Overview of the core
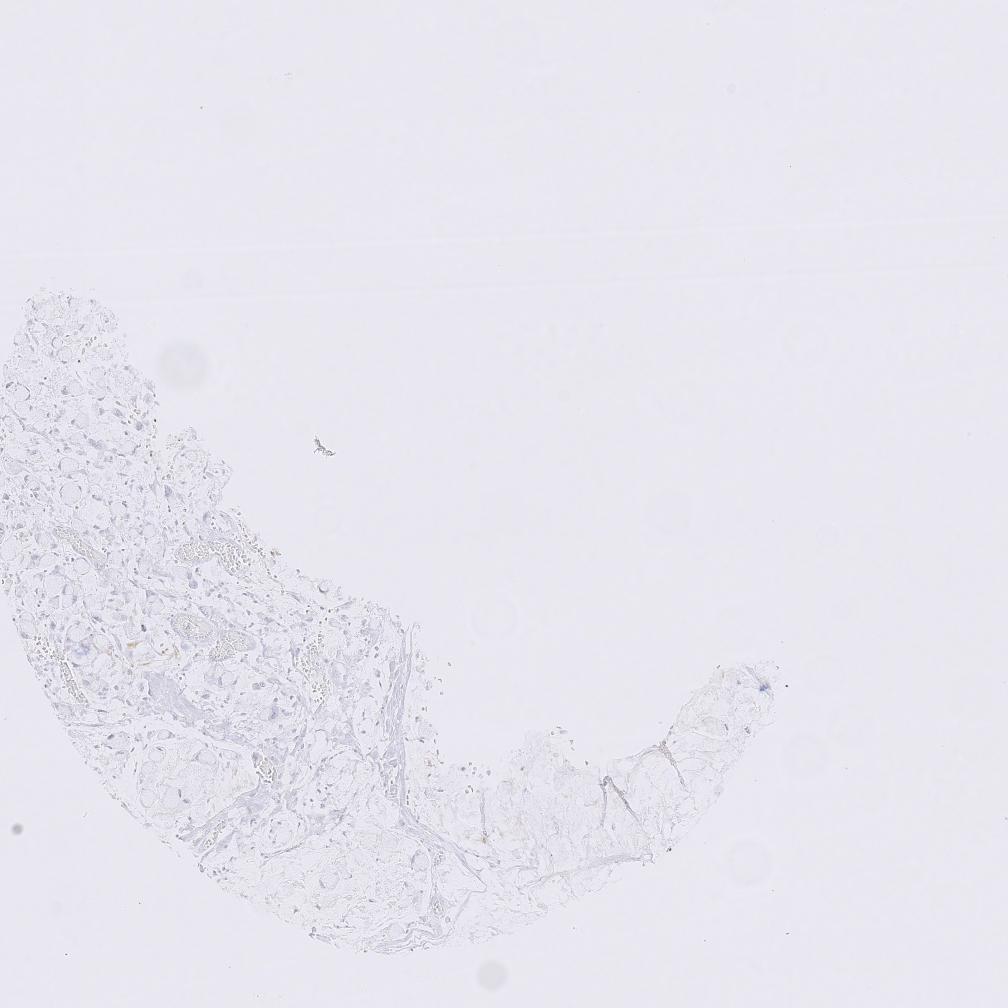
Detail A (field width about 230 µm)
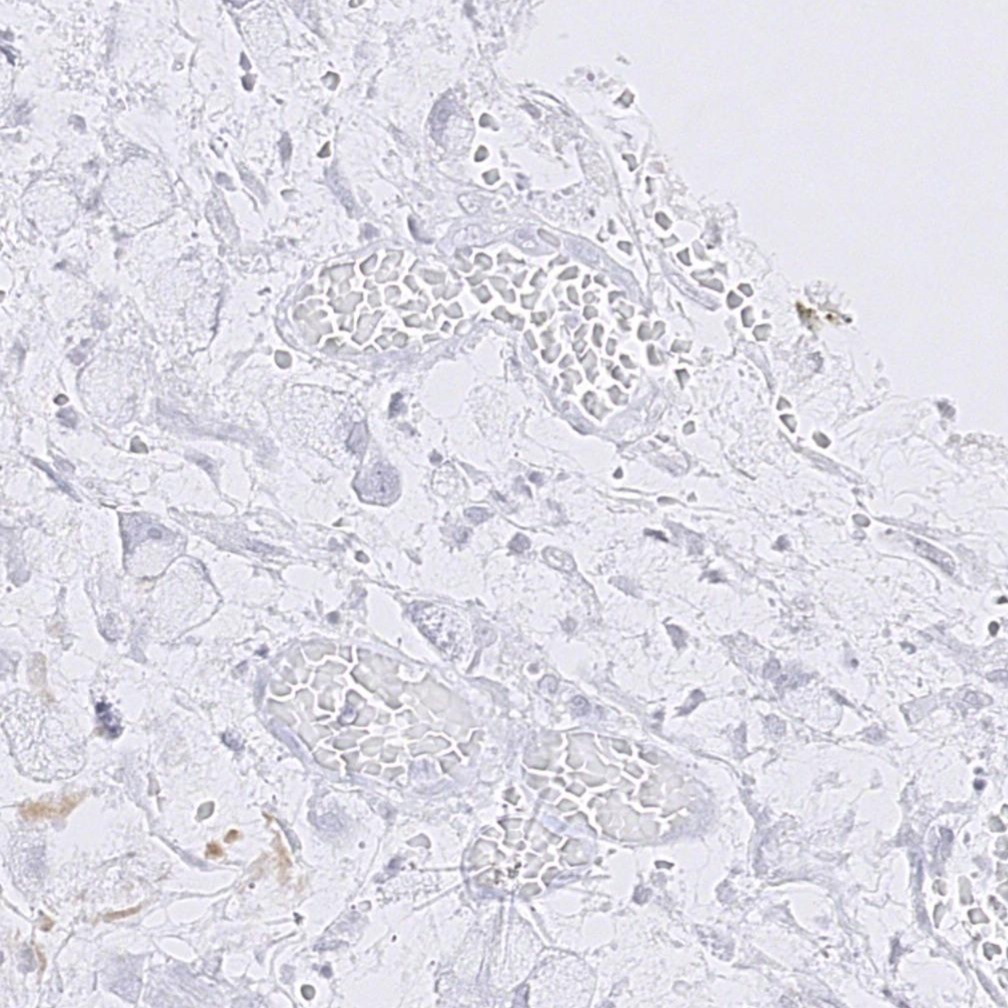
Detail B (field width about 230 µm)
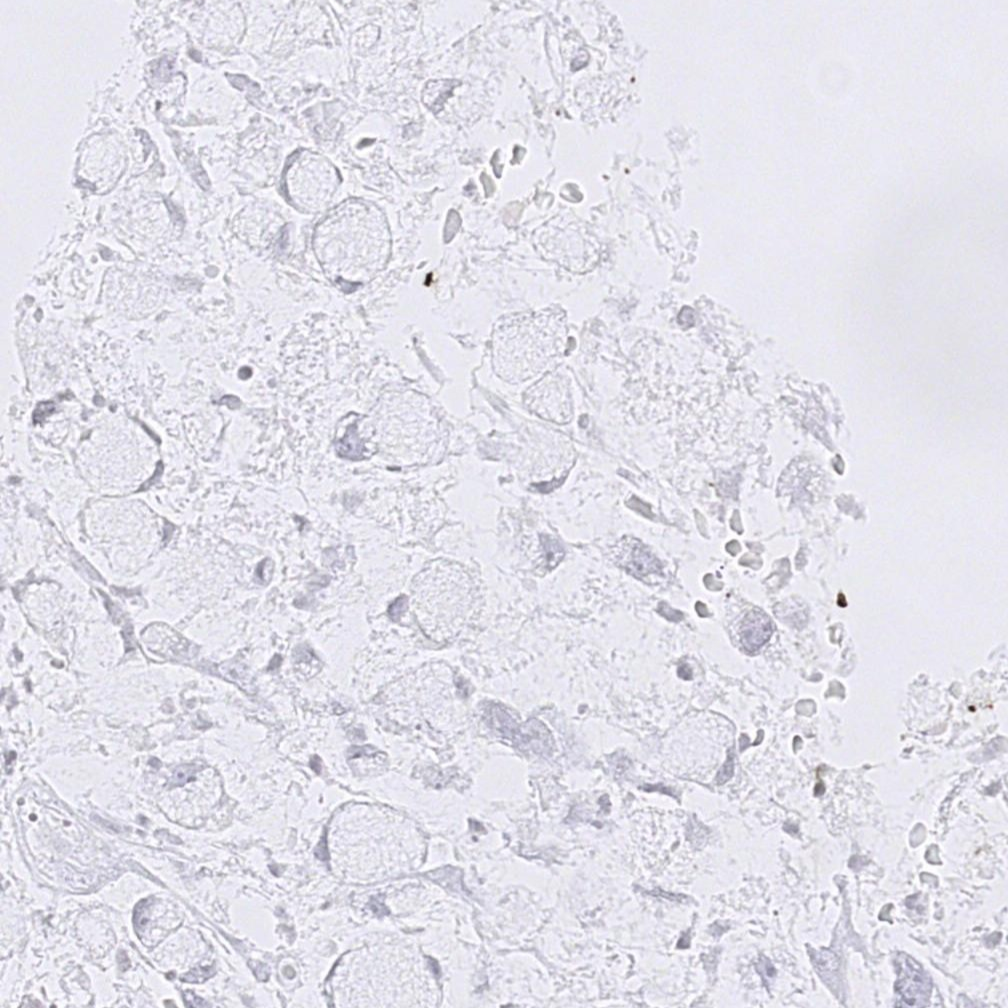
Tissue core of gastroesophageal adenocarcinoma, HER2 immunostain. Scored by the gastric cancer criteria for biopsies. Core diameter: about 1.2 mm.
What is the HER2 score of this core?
Score 0, which is negative.